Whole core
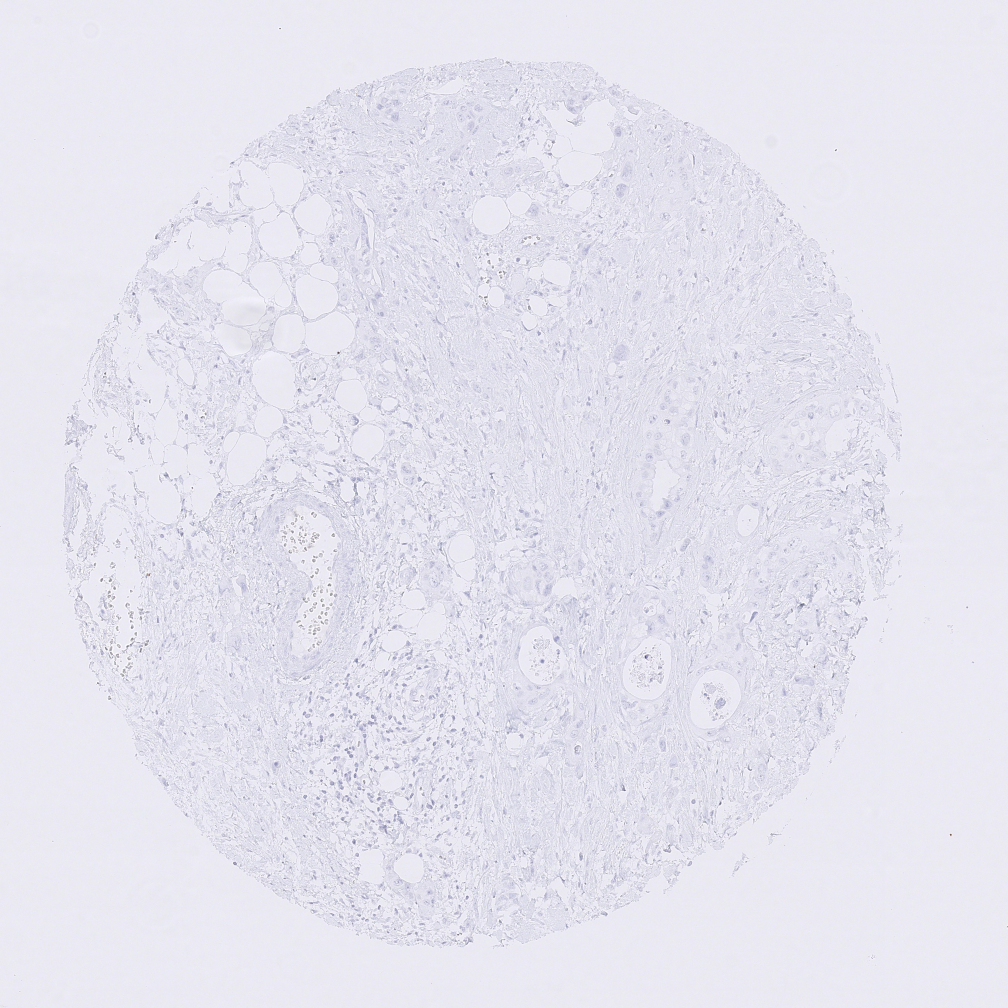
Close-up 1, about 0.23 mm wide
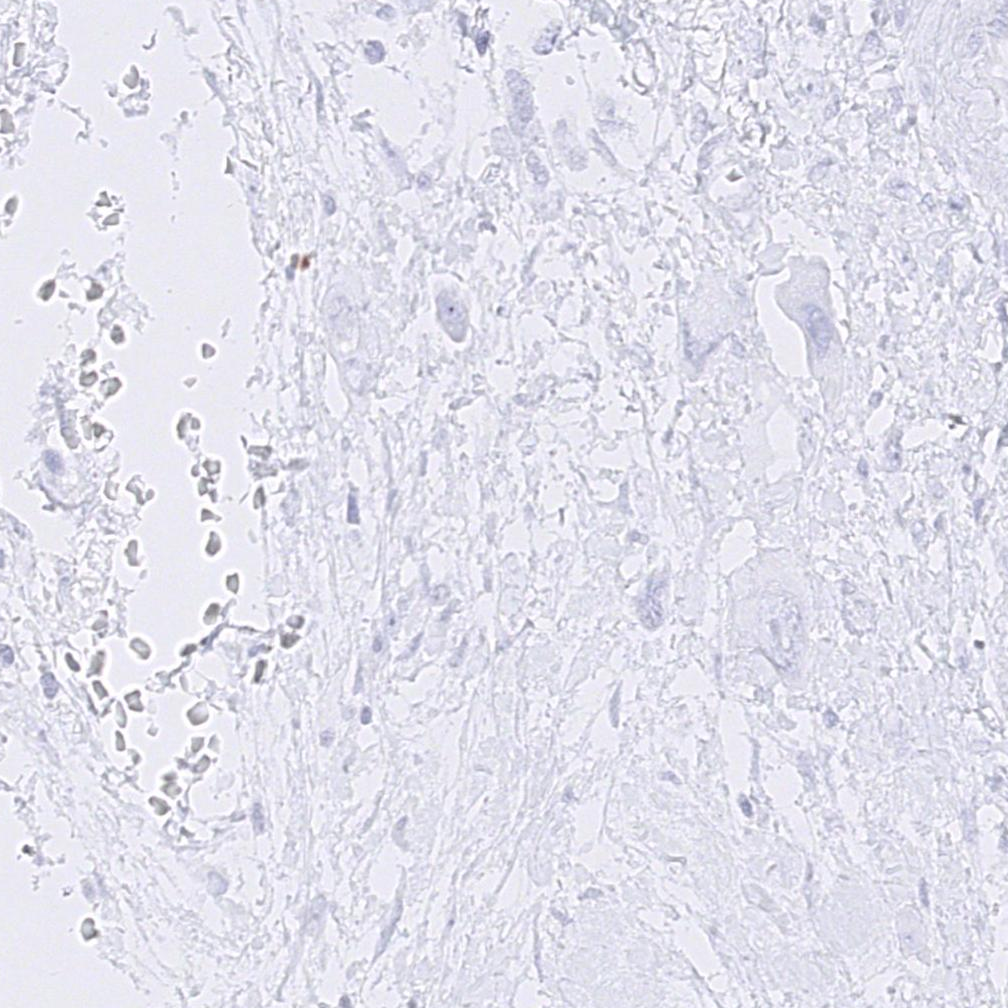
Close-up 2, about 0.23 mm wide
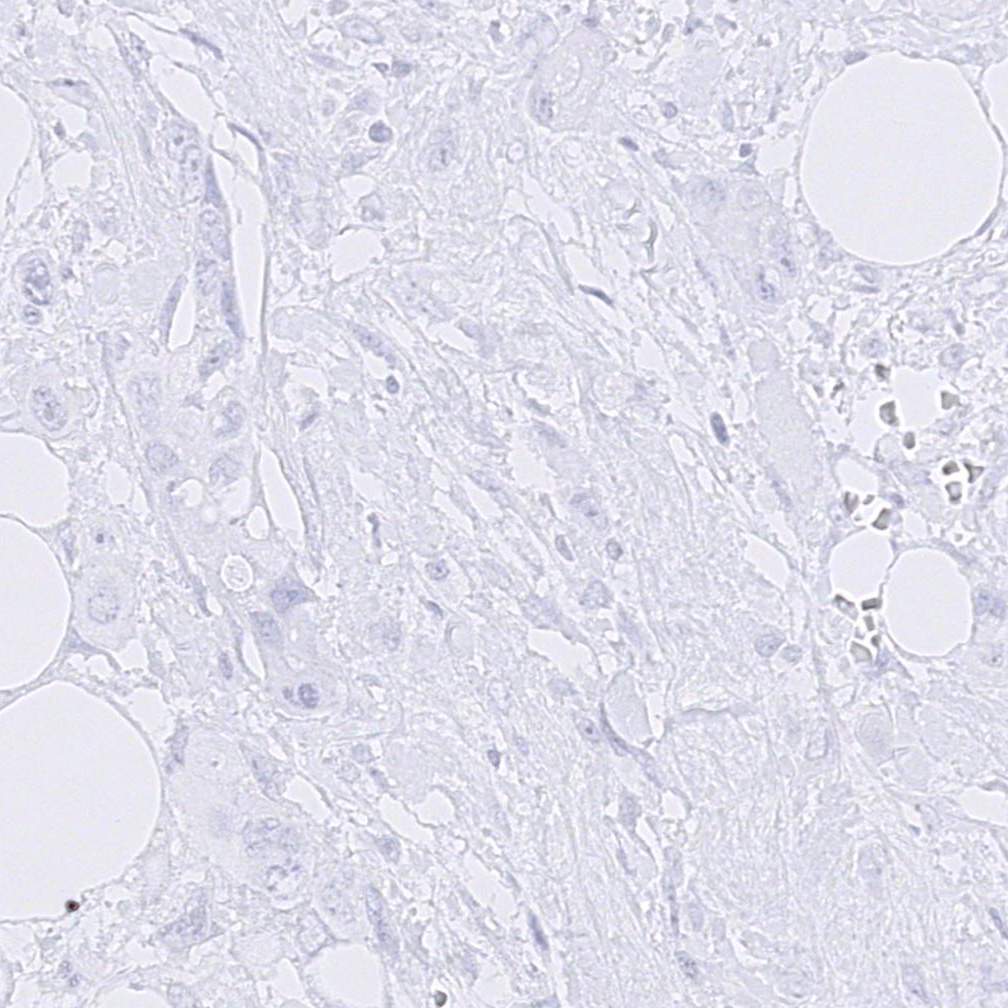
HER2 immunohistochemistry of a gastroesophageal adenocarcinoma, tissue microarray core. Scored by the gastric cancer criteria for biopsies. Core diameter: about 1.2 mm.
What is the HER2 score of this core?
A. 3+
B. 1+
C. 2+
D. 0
D. 0